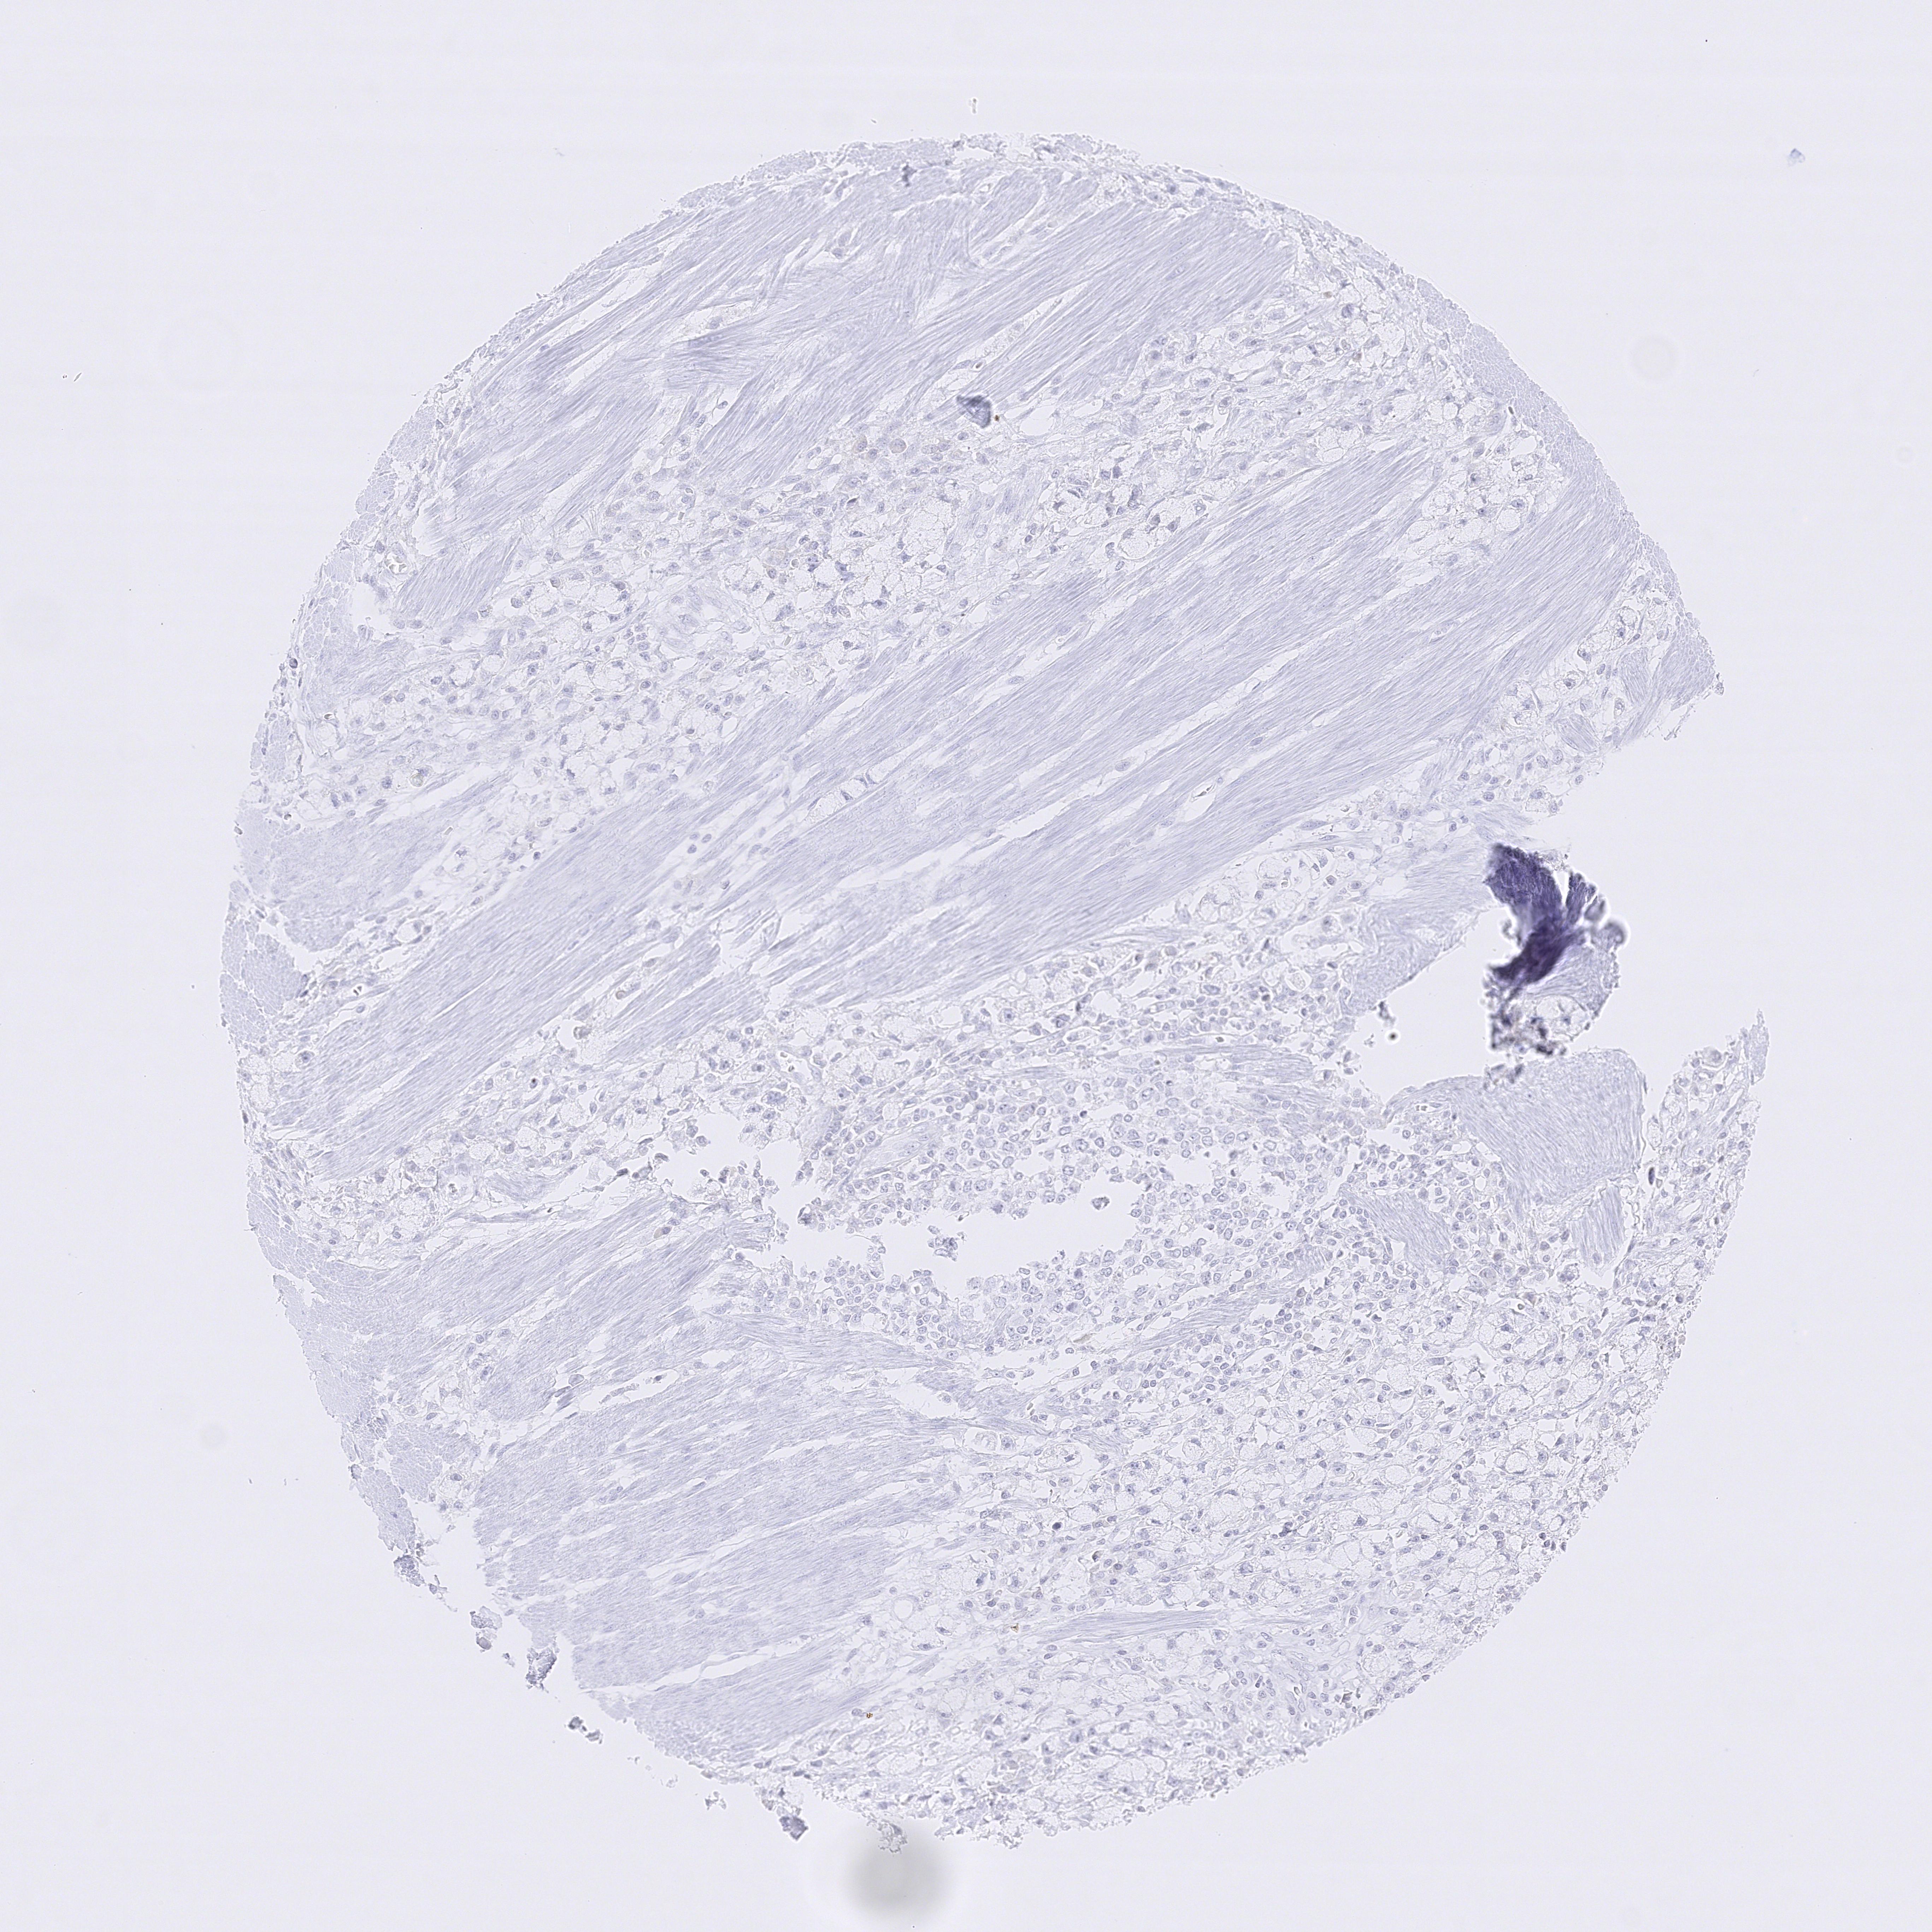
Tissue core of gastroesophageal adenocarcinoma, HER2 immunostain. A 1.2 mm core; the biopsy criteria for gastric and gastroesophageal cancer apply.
{"her2_score": "0", "interpretation": "negative"}